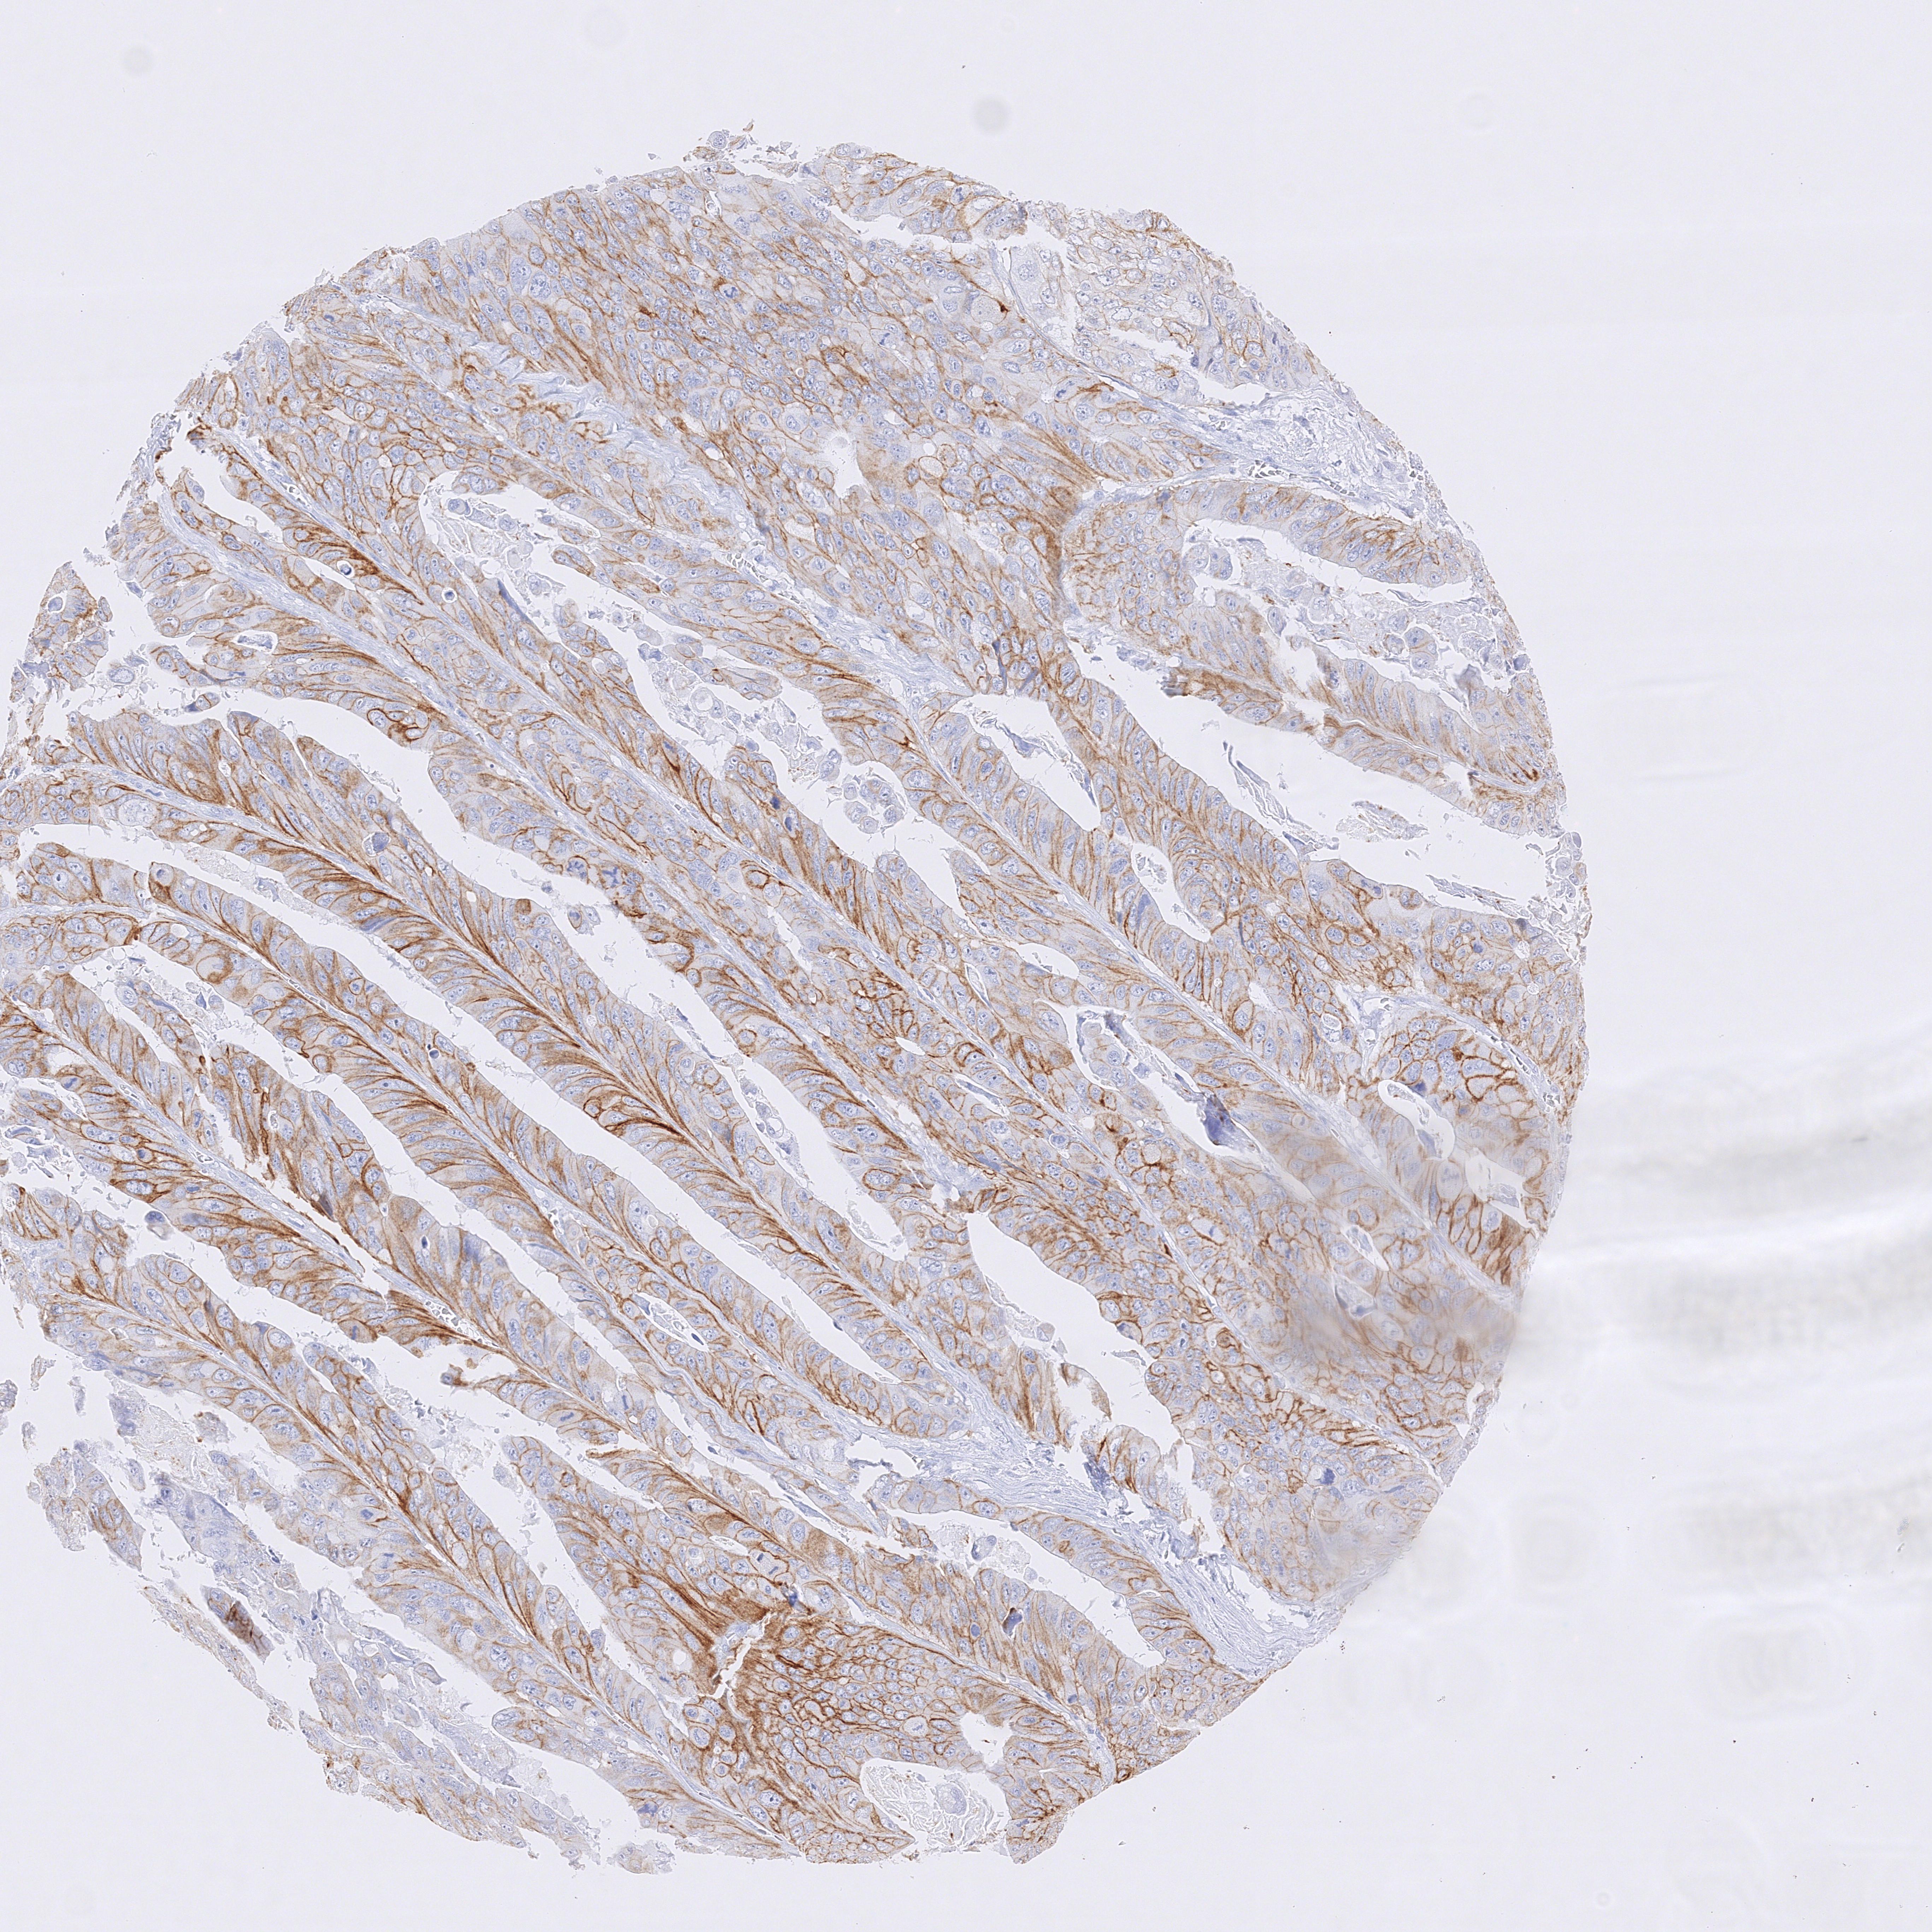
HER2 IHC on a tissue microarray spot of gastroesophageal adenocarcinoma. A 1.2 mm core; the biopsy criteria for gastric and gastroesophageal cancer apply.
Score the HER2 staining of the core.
Score 2+, which is equivocal.
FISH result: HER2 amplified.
IHC 2+ with this result gives a final HER2 status of positive.